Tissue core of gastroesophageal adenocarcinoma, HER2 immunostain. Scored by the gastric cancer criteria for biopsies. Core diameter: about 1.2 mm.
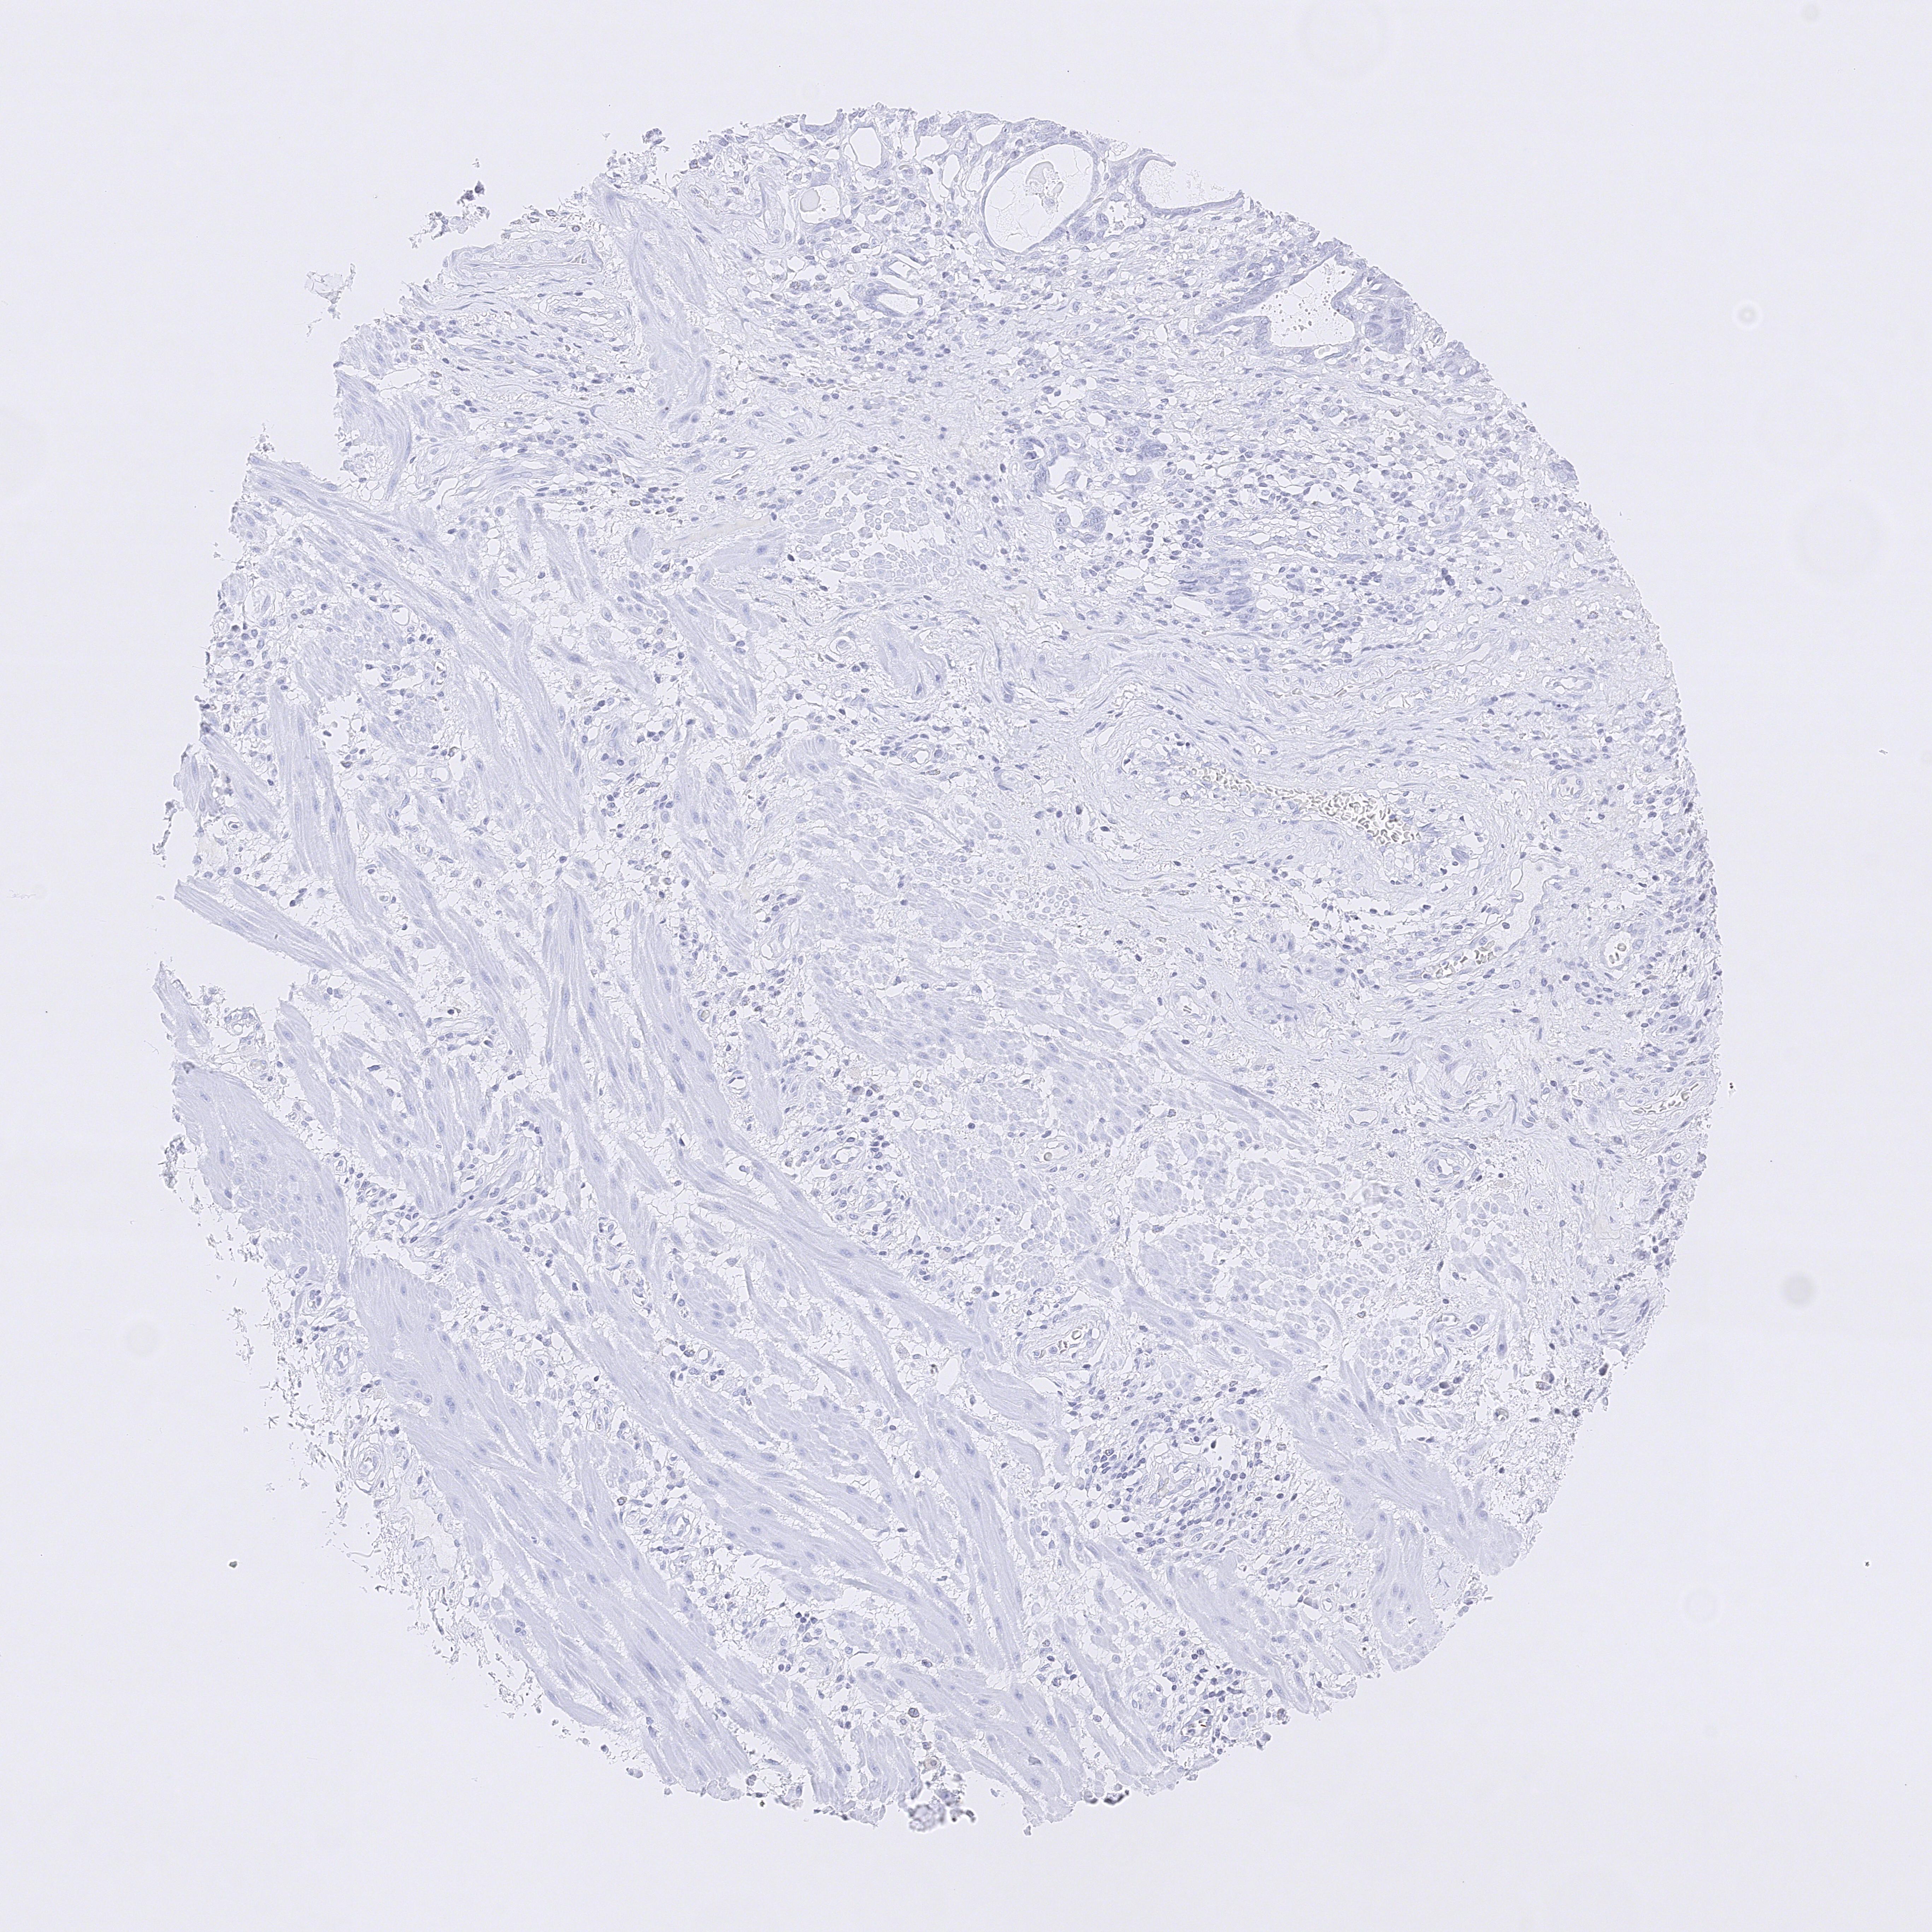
{"her2_ihc_score": "0", "interpretation": "negative"}